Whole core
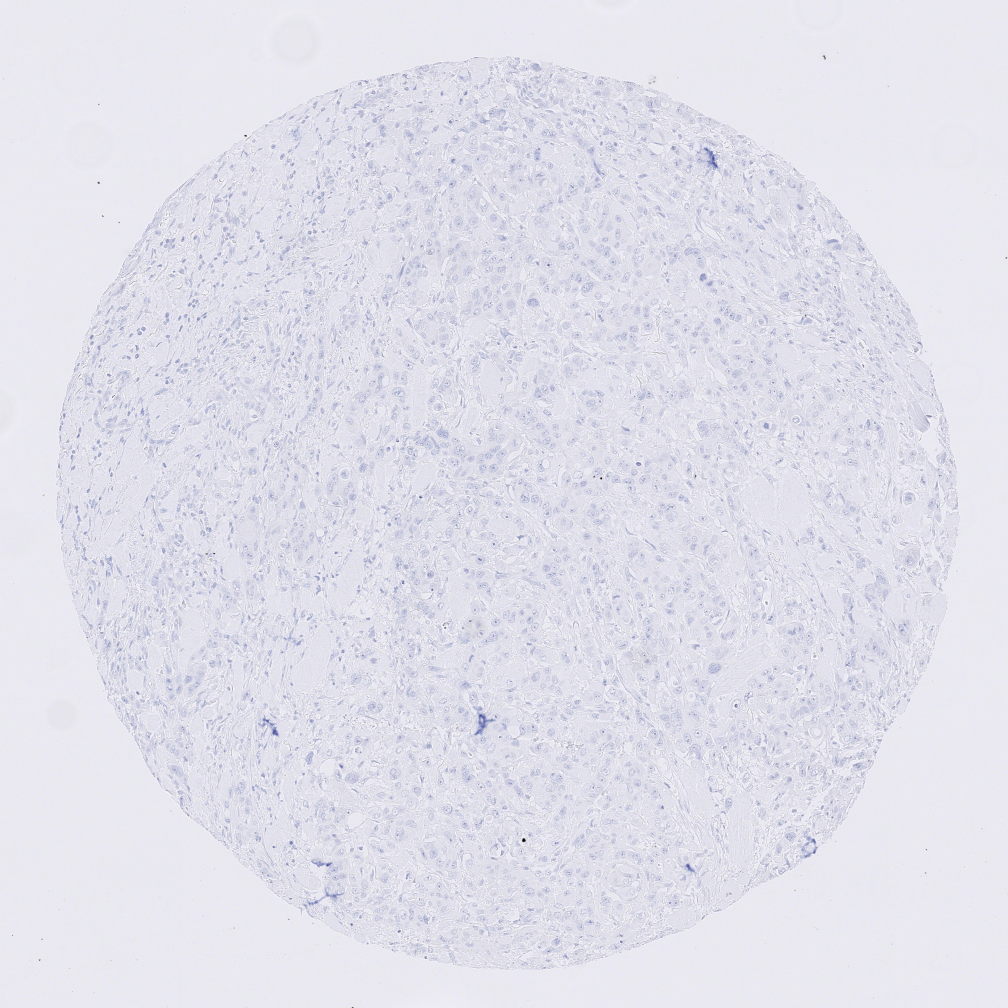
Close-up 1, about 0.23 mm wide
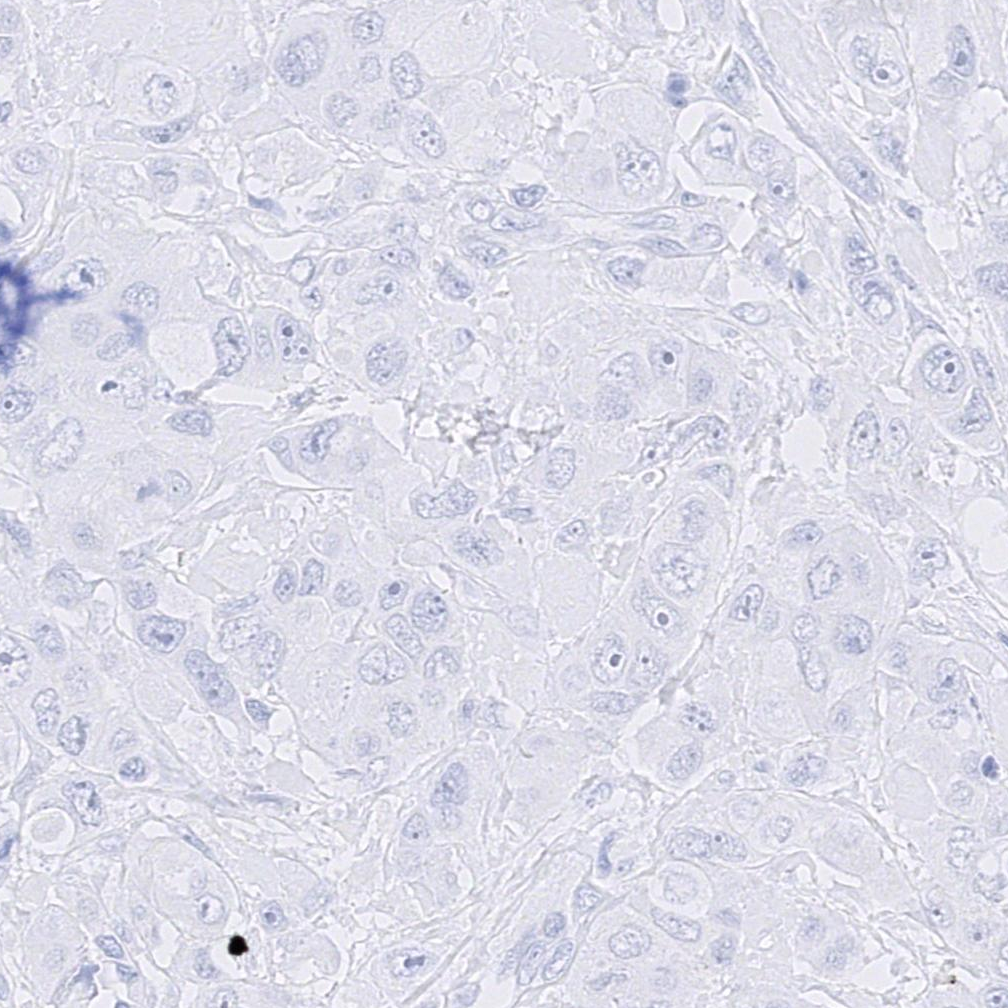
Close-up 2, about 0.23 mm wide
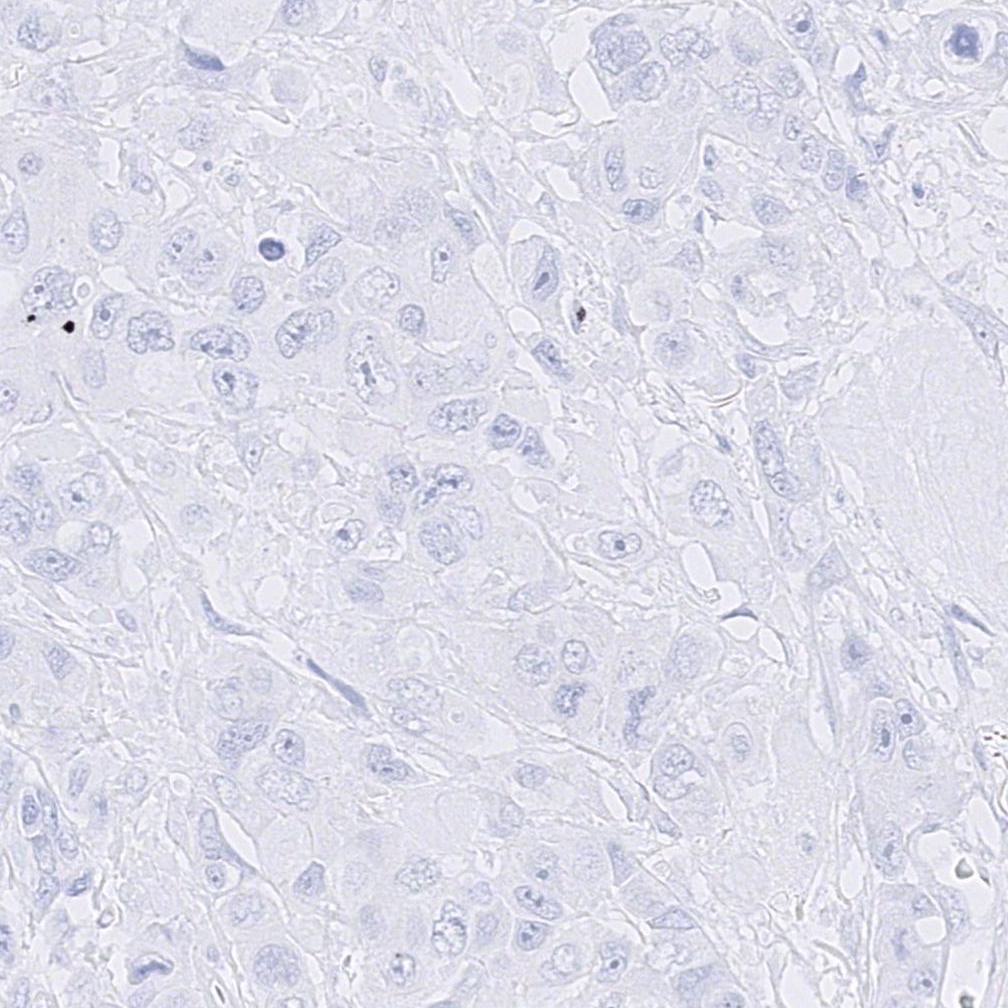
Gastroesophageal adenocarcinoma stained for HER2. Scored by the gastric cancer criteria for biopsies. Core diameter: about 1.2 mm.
HER2 score: 0
Interpretation: negative